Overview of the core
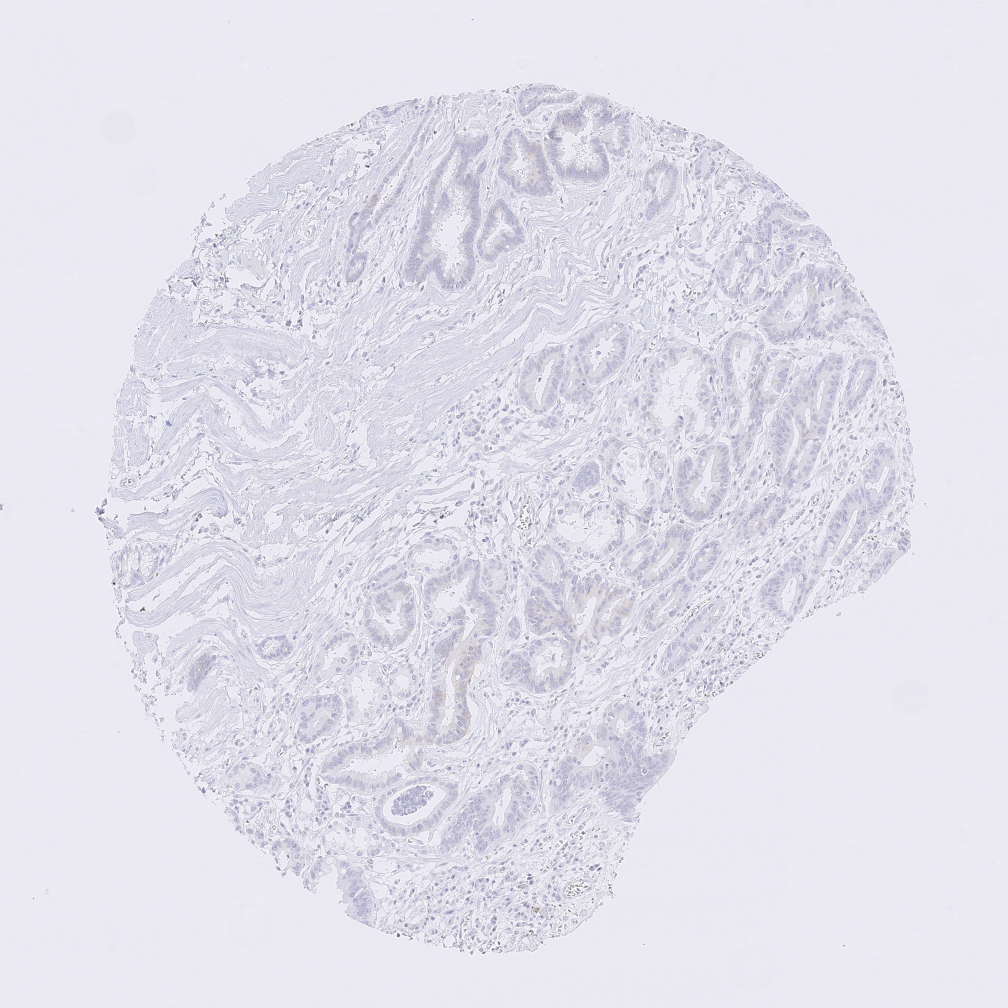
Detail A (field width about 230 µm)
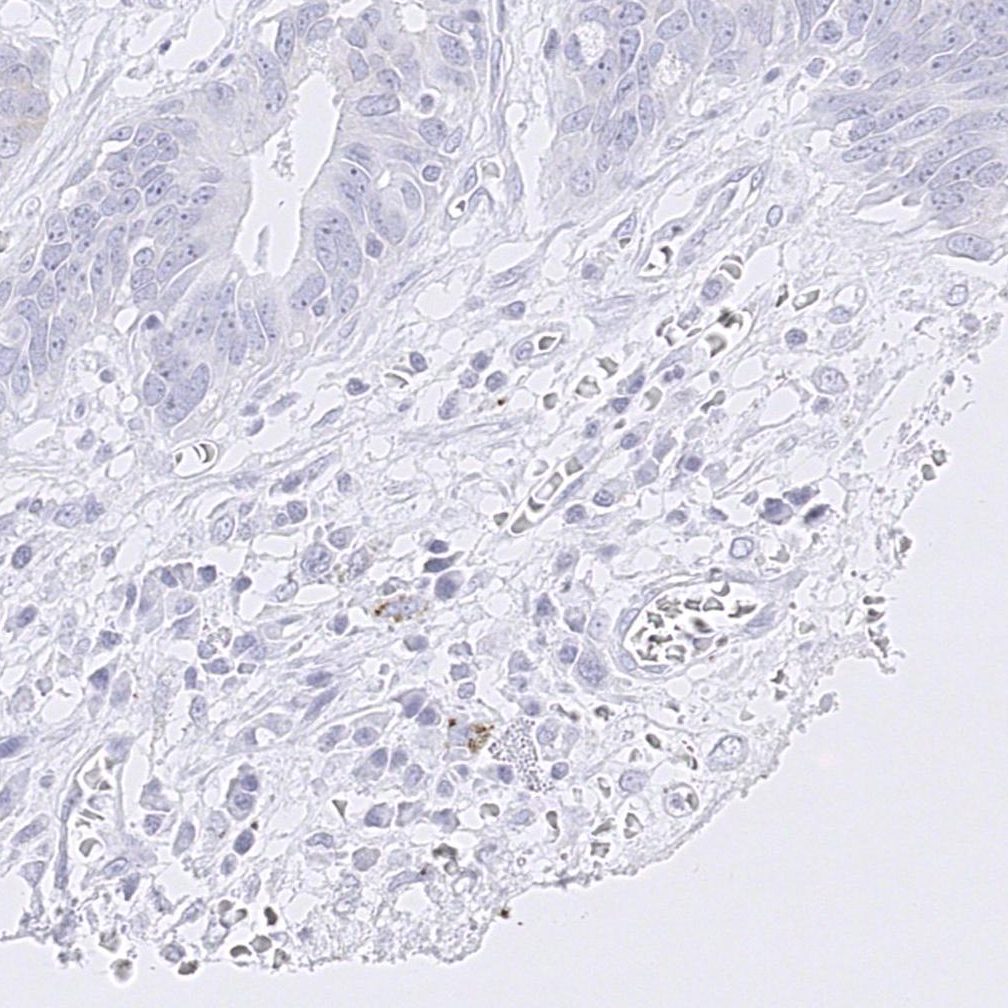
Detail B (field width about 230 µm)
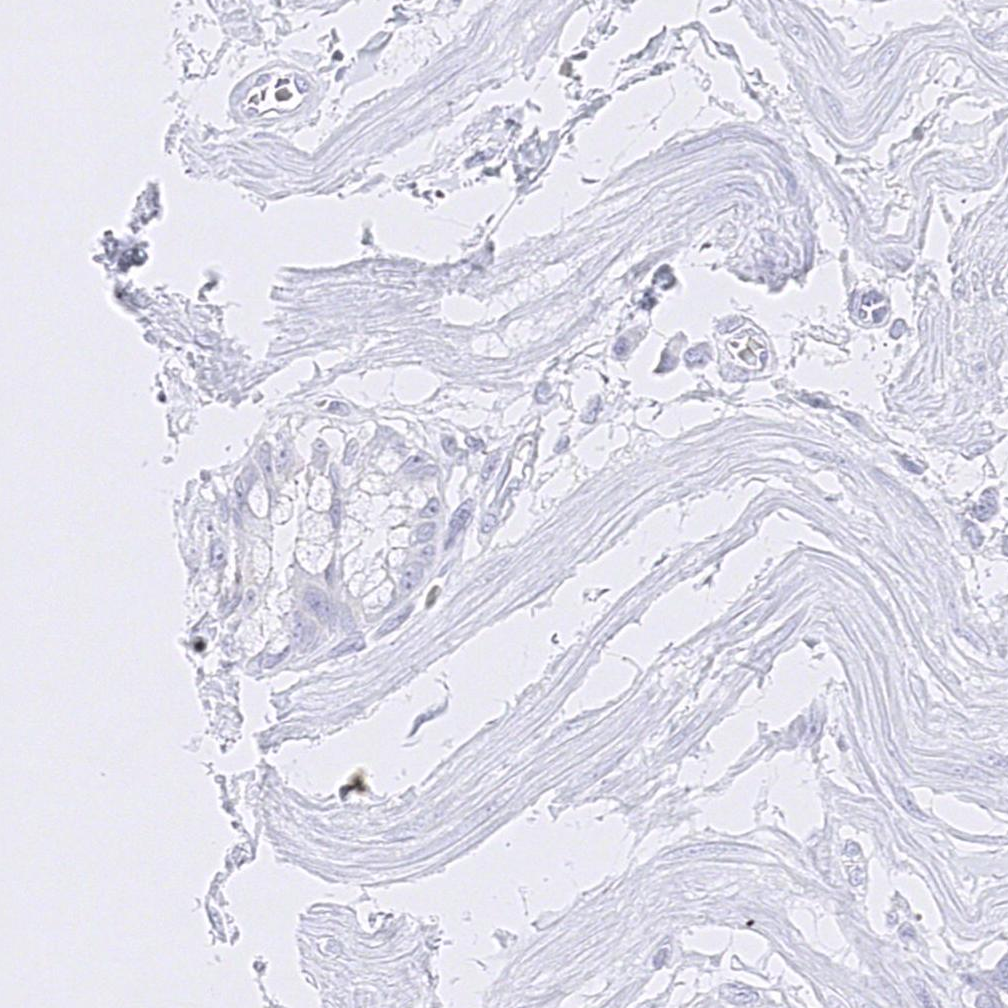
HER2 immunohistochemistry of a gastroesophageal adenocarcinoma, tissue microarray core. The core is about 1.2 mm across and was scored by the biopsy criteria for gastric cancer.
HER2 IHC score 0, negative.